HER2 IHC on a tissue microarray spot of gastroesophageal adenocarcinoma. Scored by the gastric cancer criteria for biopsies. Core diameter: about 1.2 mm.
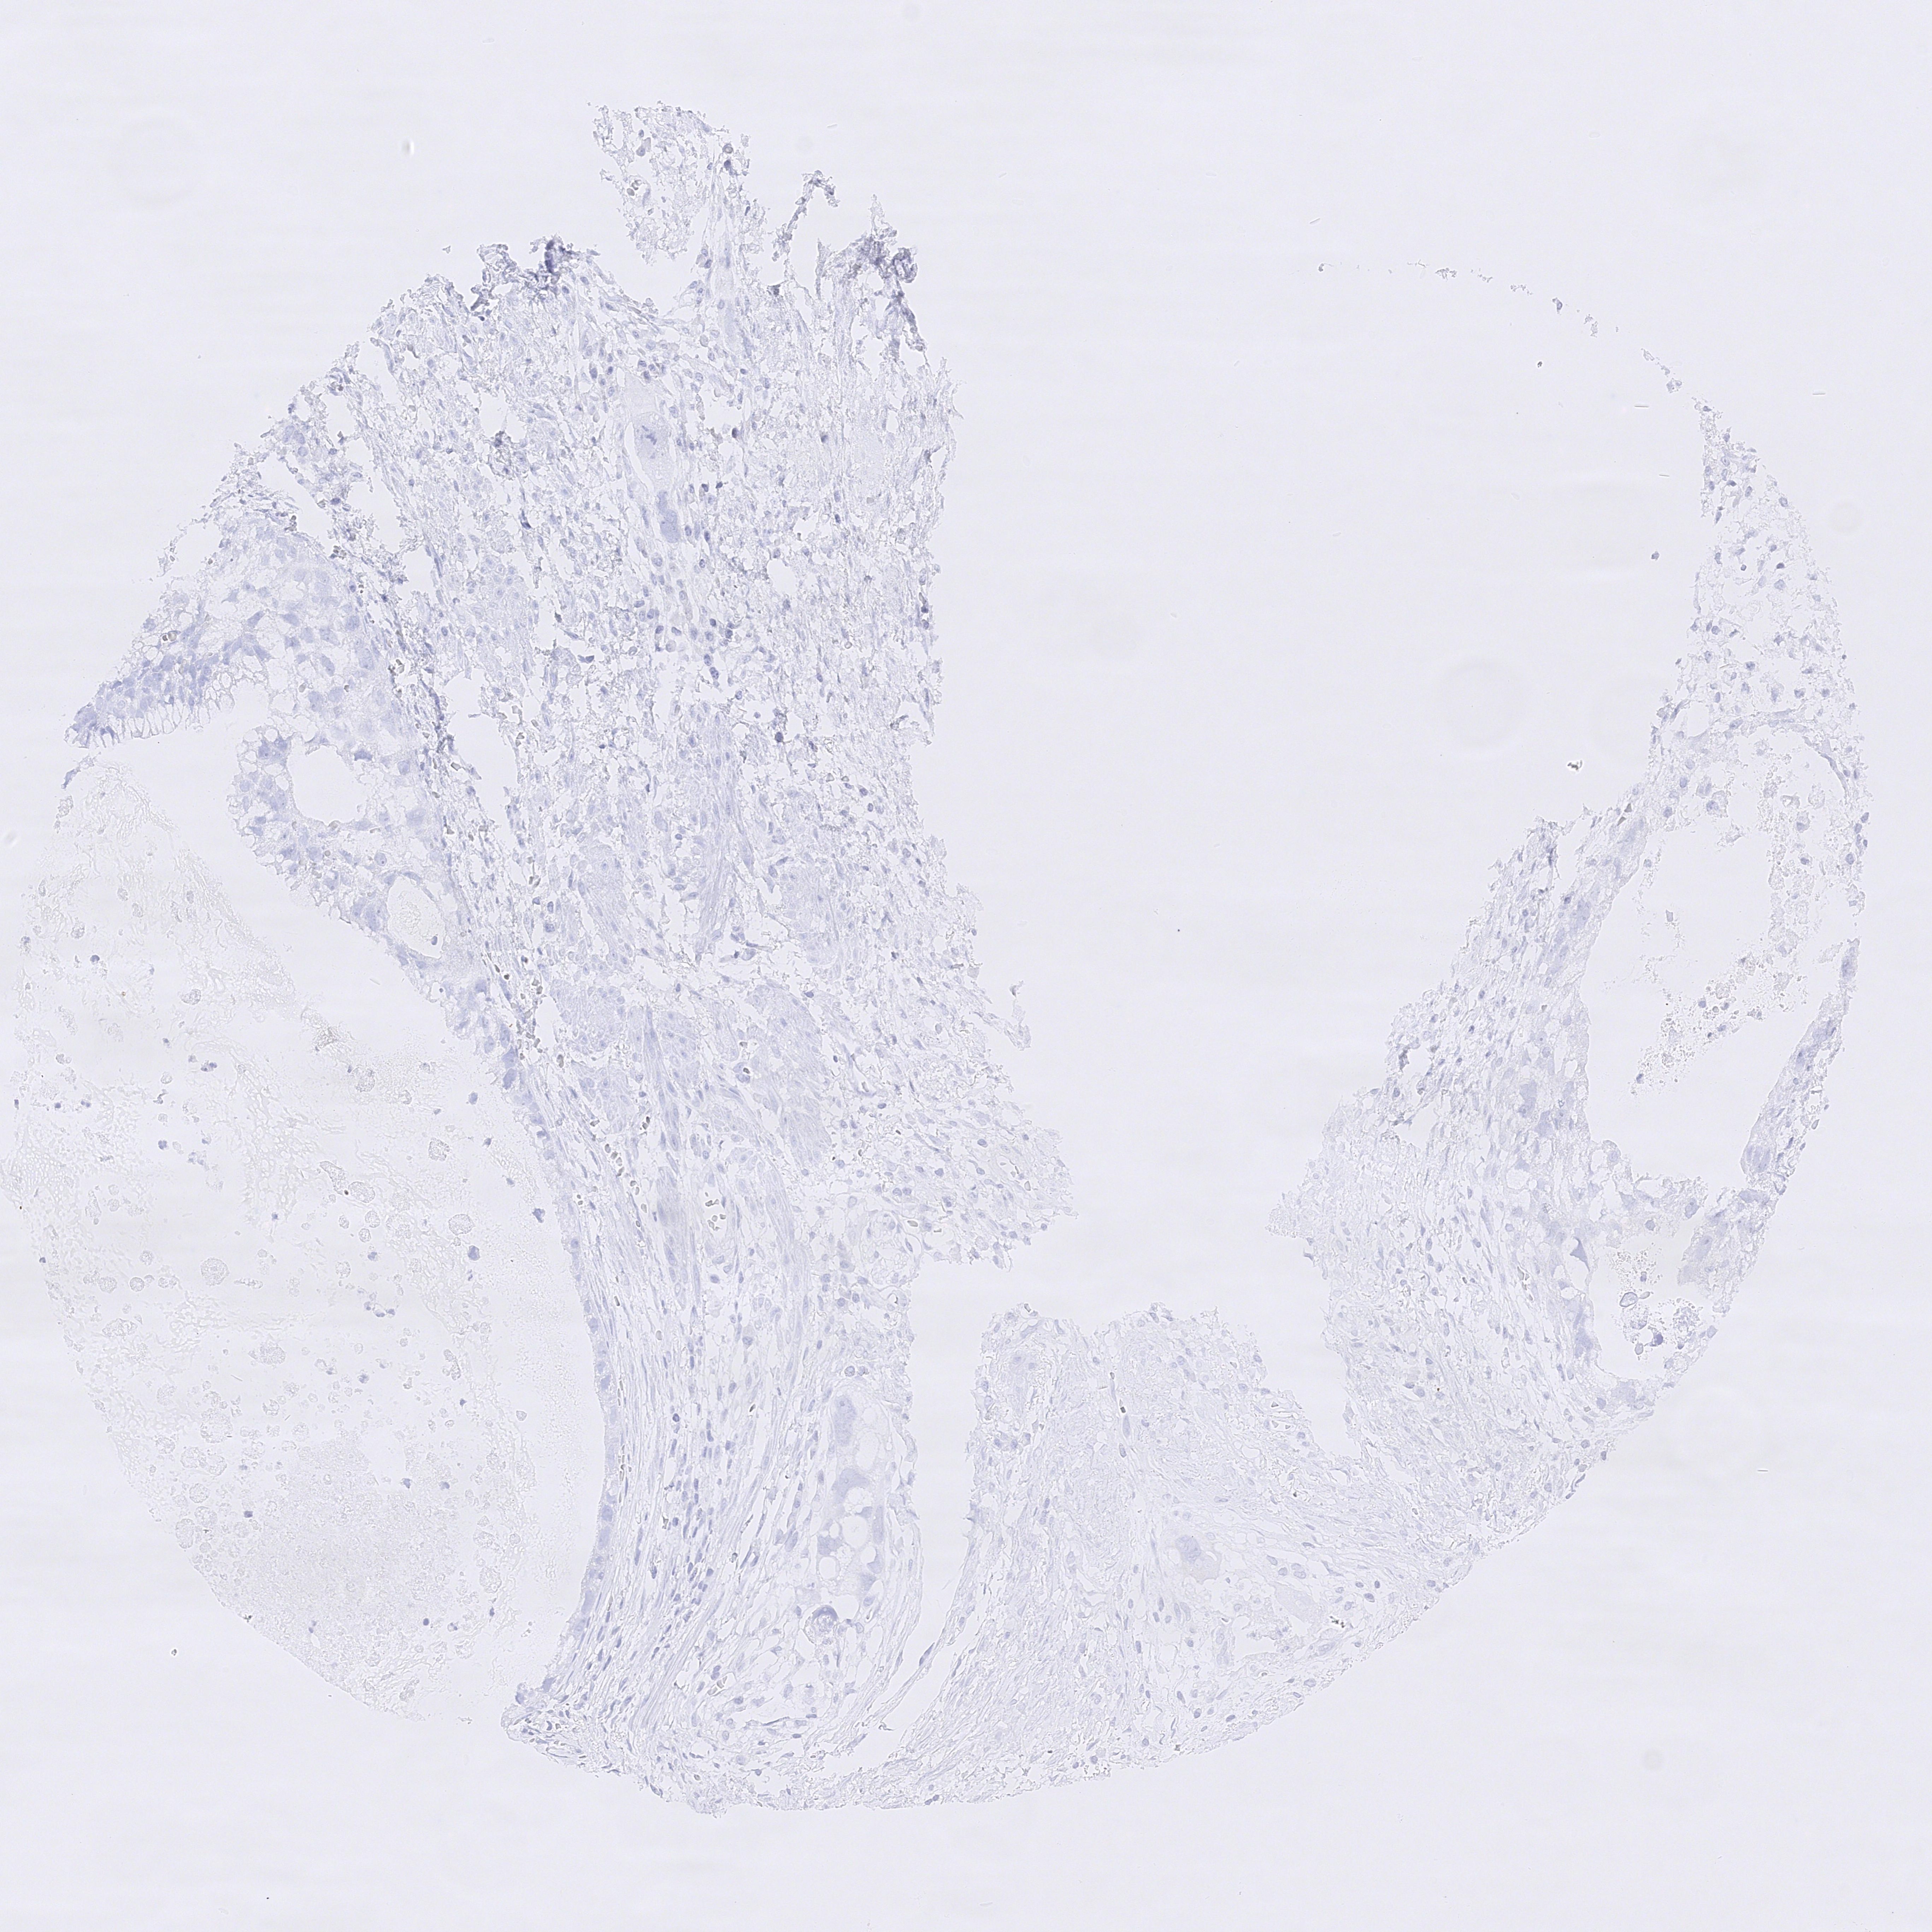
Score 0, which is negative.